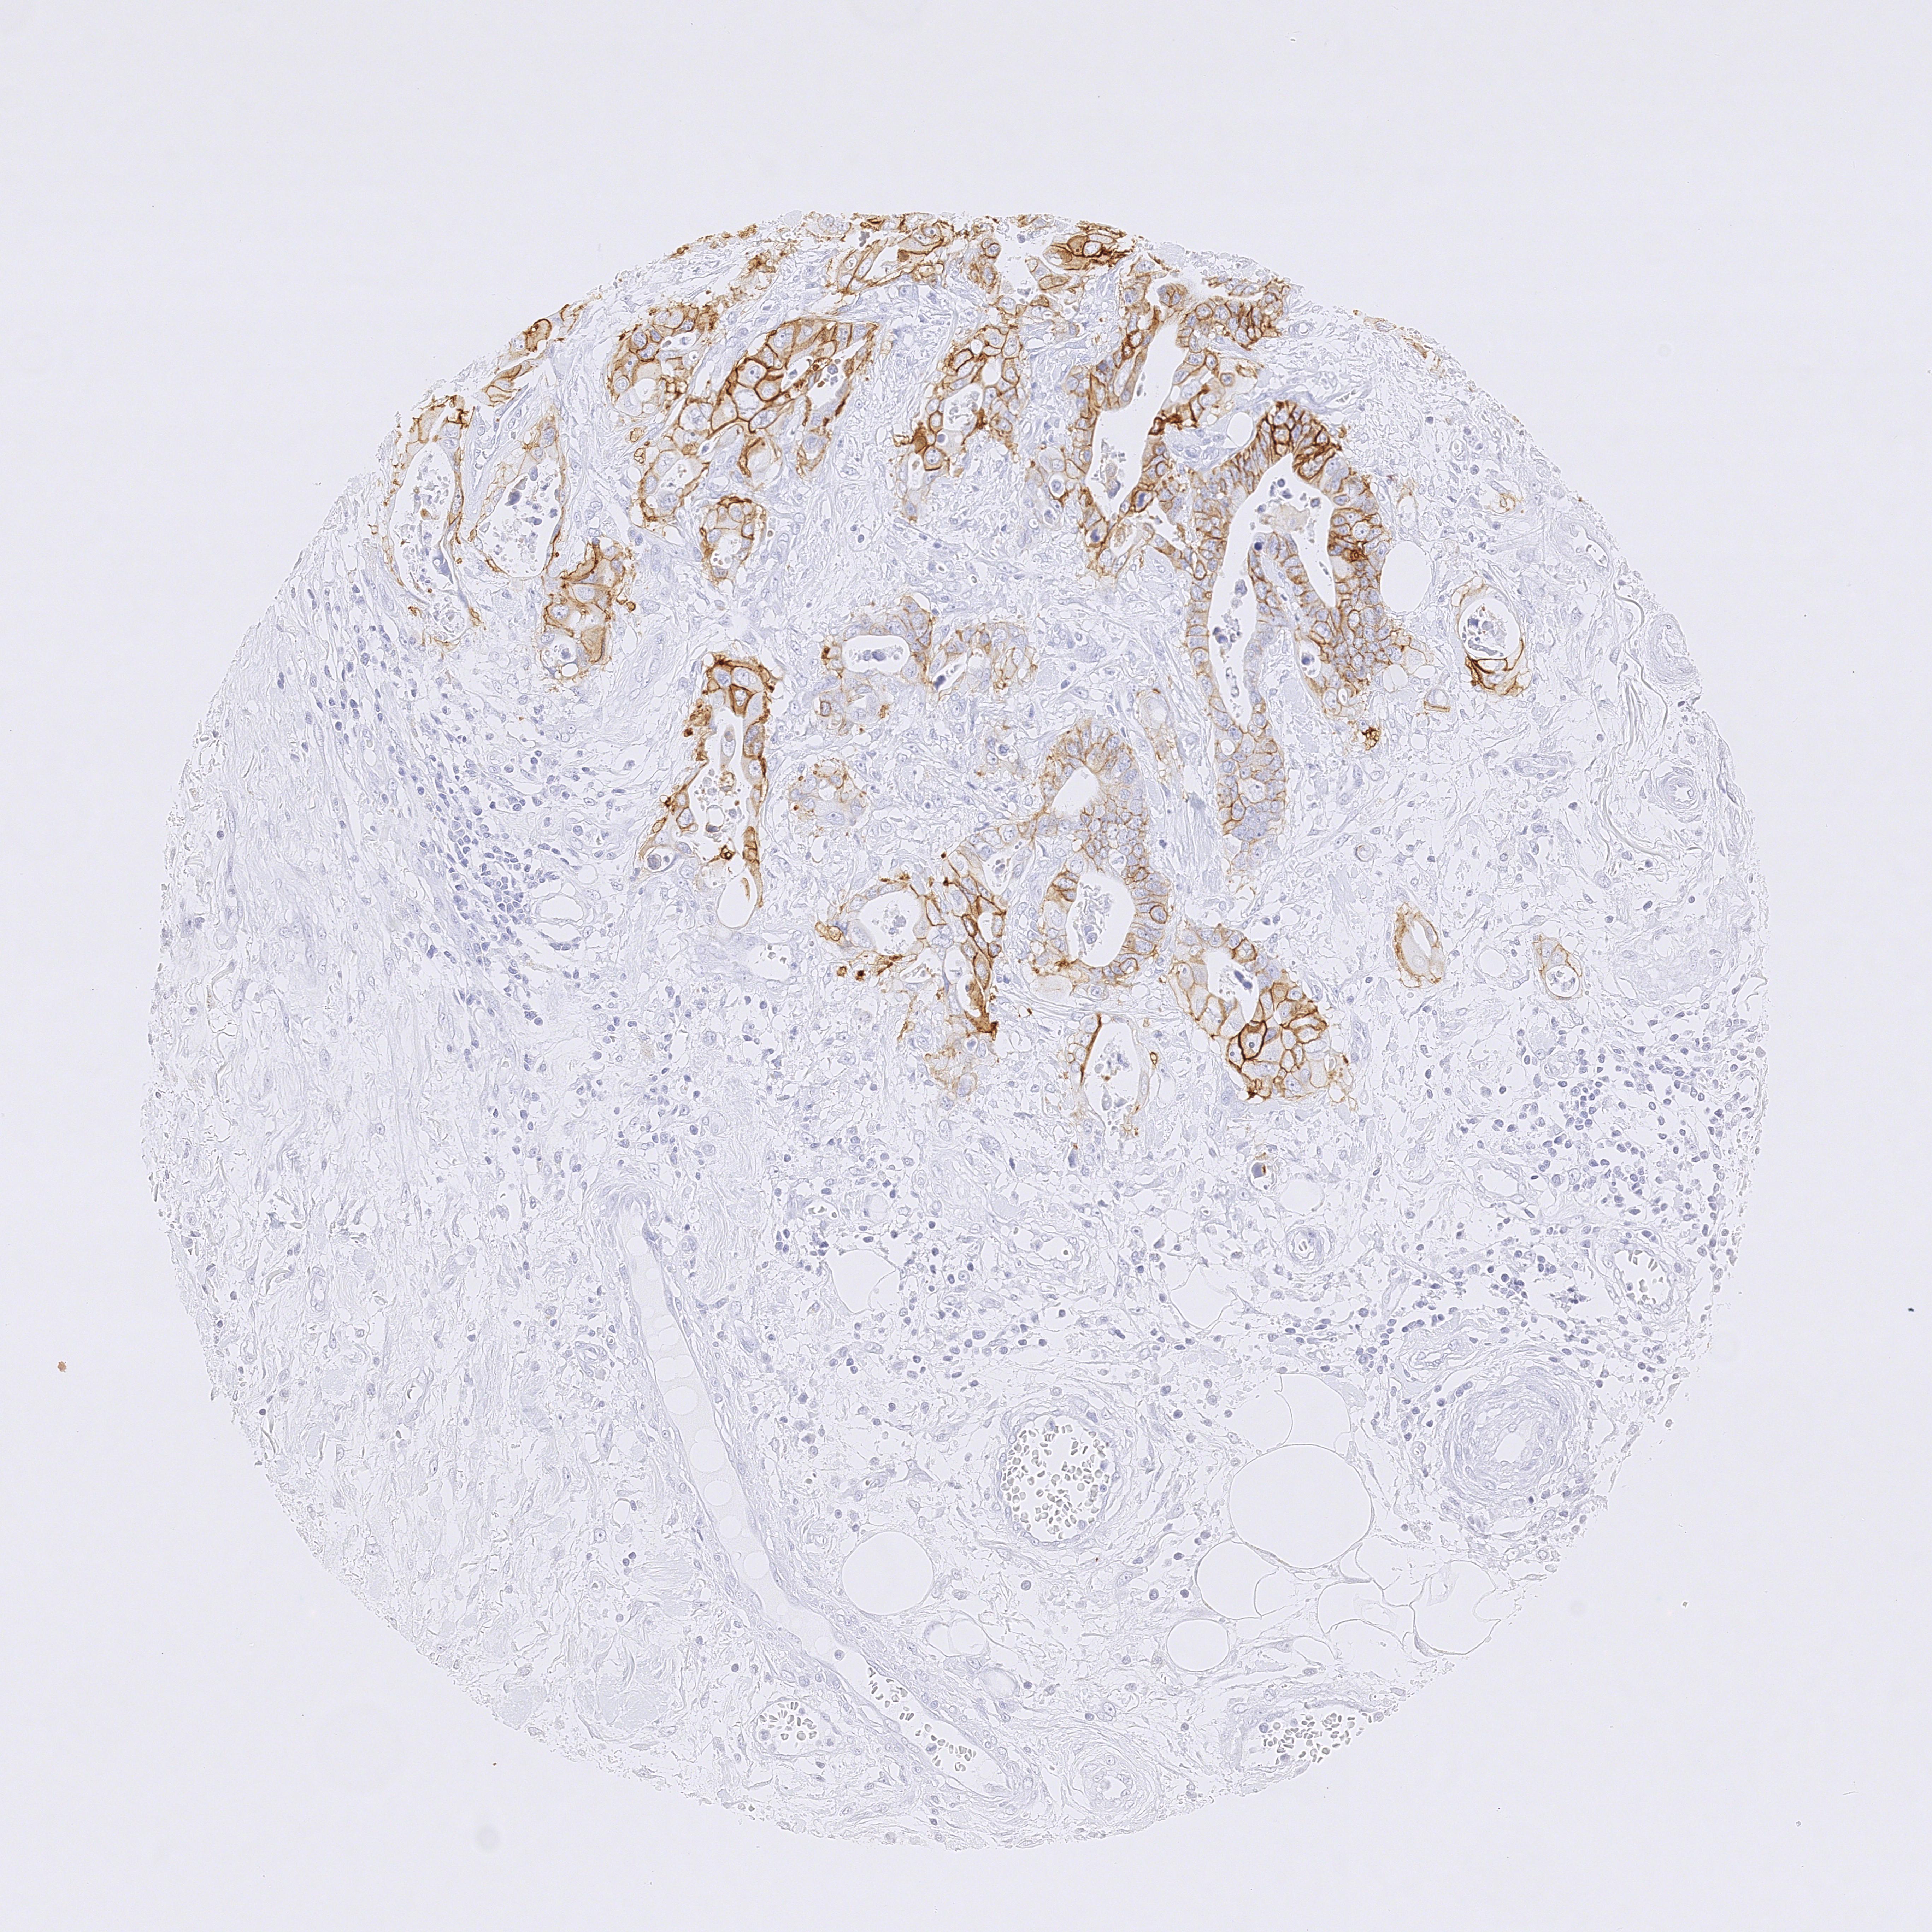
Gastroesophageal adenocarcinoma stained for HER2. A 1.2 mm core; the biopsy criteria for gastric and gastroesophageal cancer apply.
IHC score: 2+ (equivocal).
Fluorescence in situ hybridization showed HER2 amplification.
Final HER2 status: positive.